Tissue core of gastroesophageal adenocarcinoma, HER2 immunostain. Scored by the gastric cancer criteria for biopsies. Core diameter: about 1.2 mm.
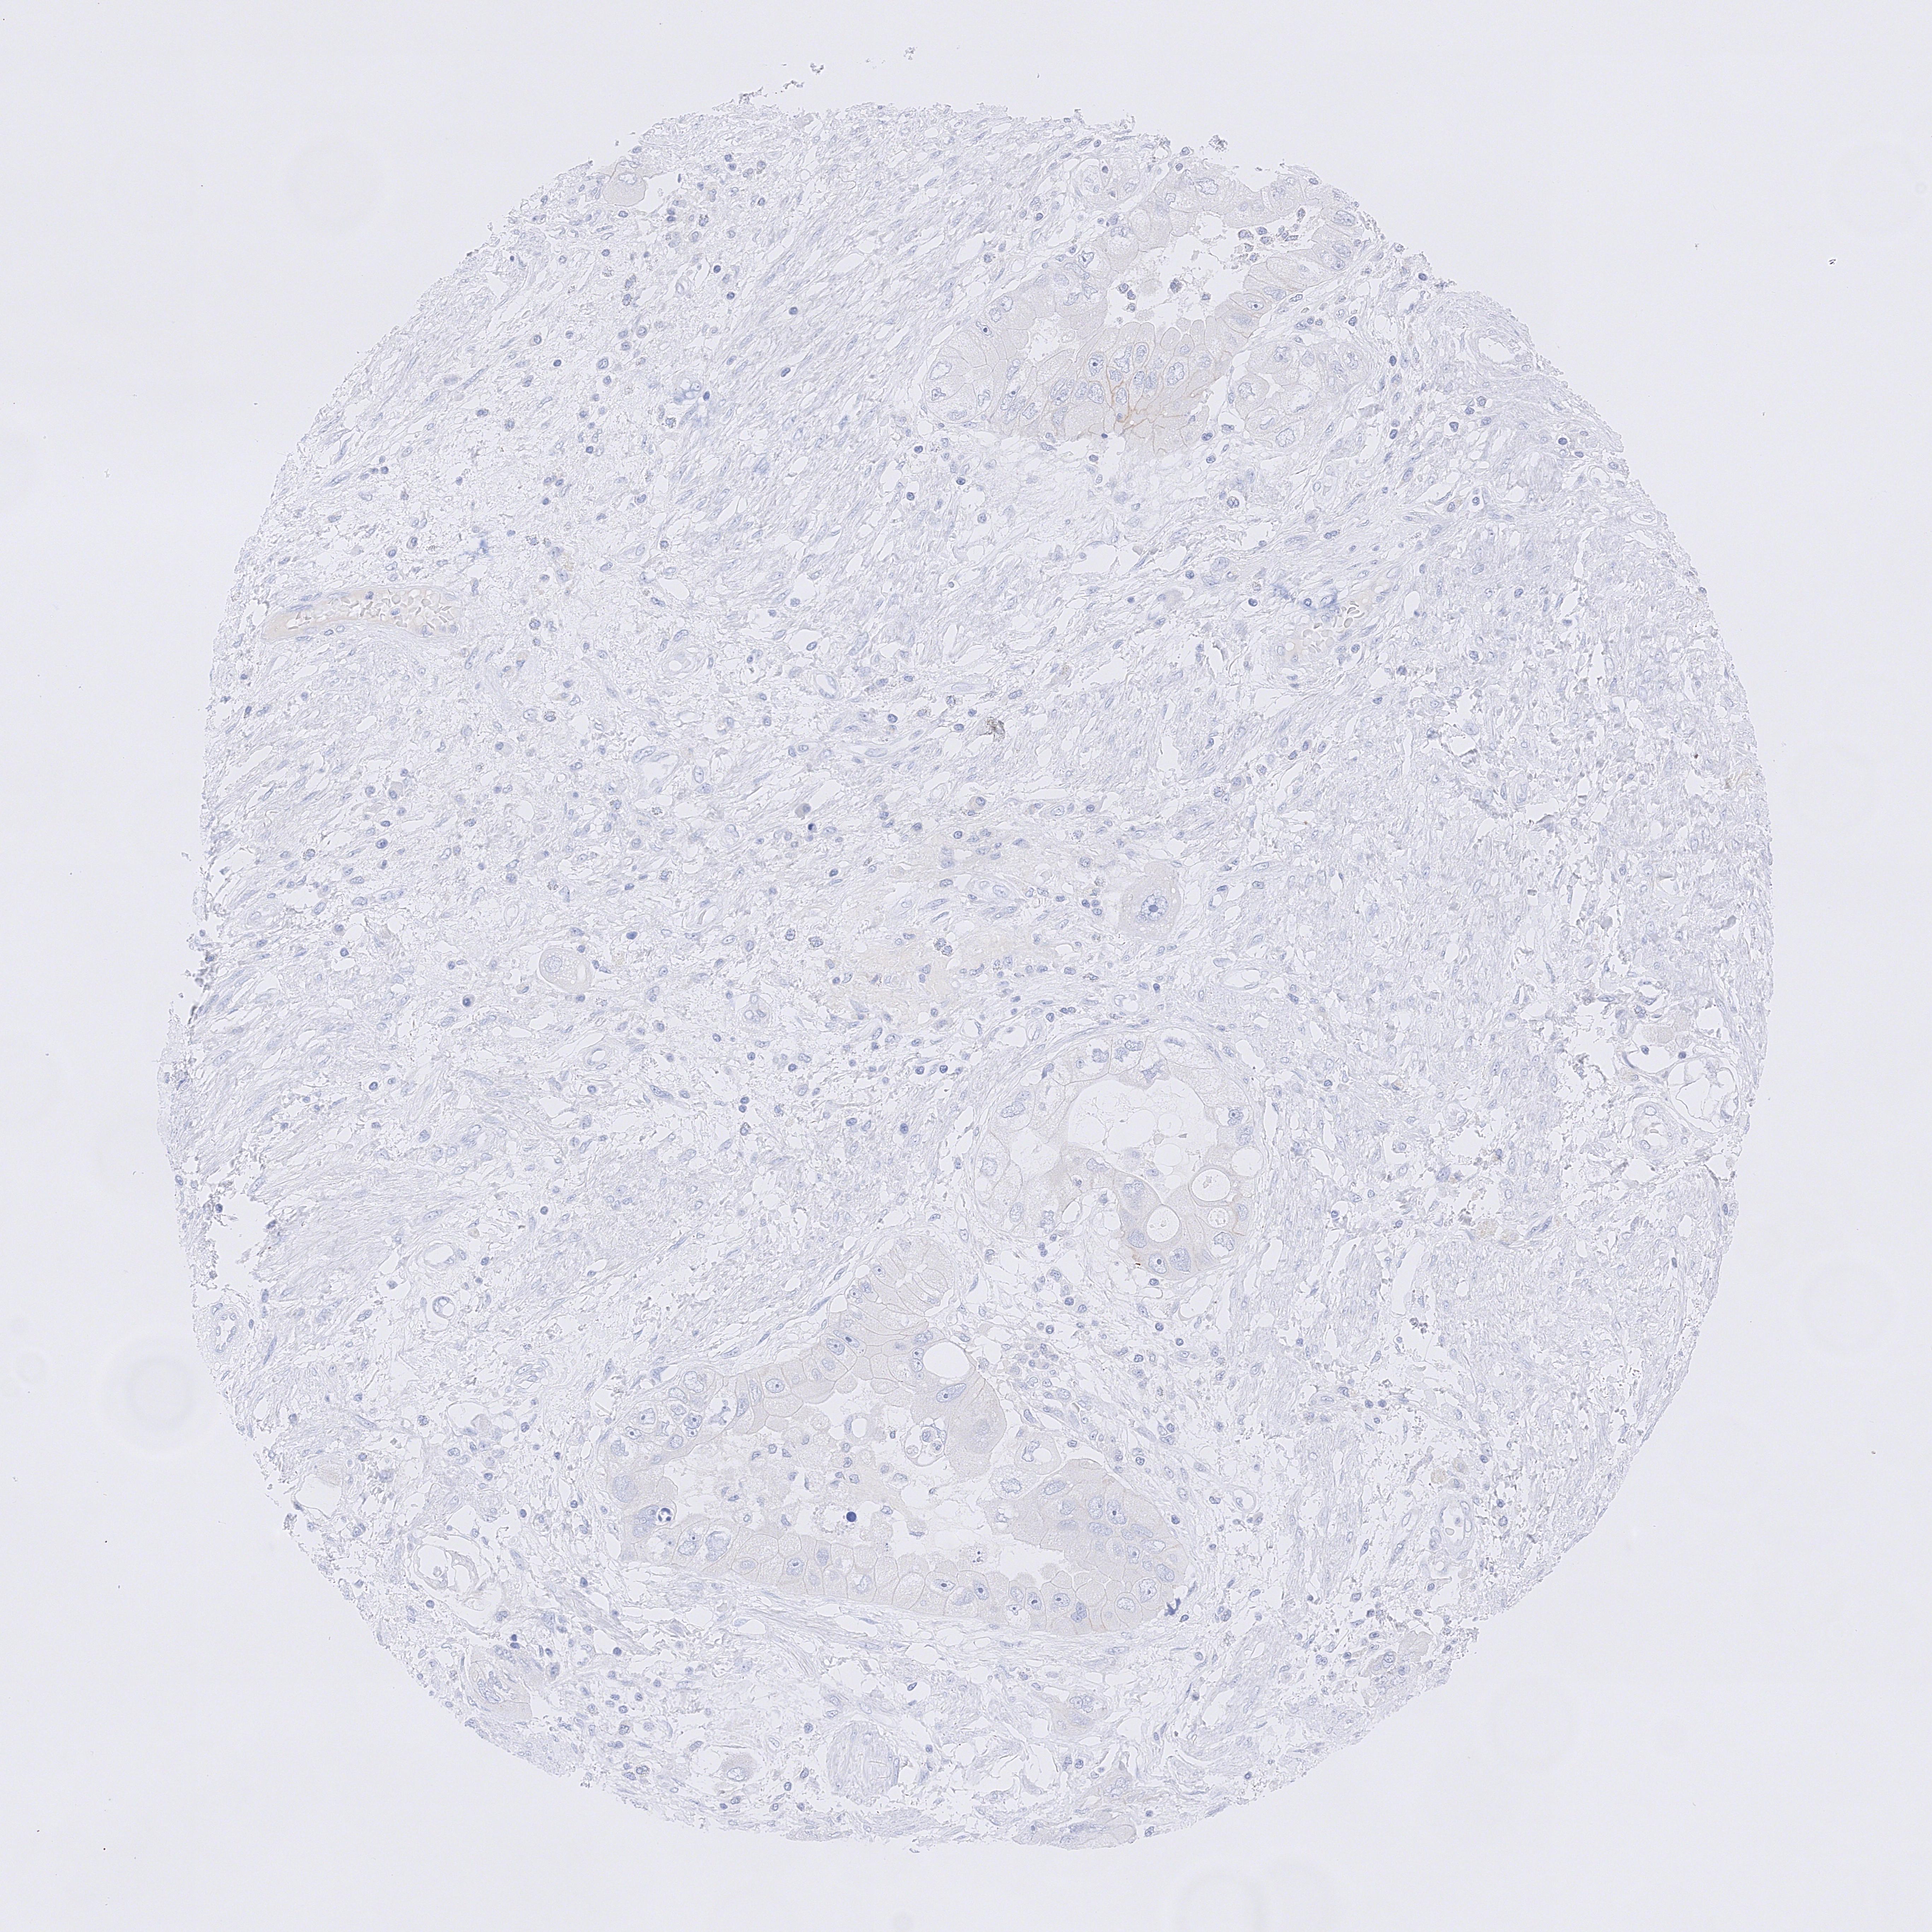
The core is HER2-negative.